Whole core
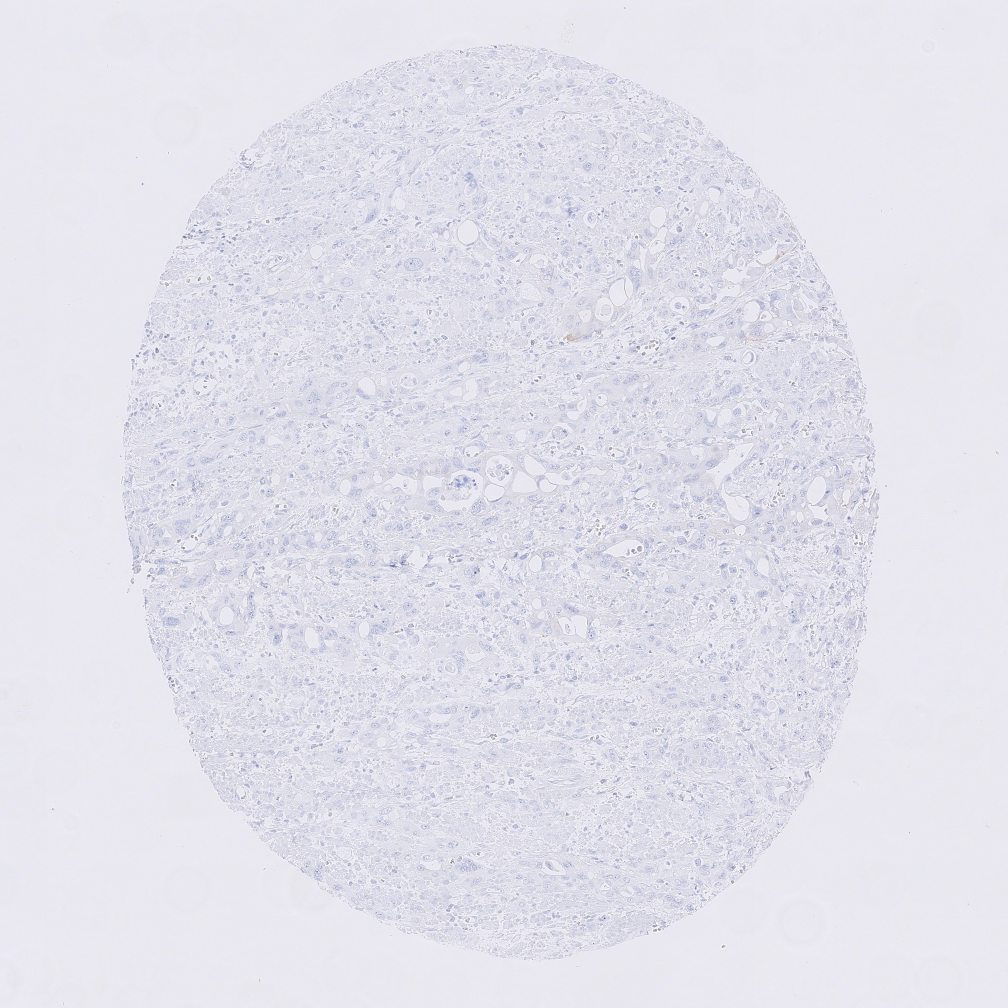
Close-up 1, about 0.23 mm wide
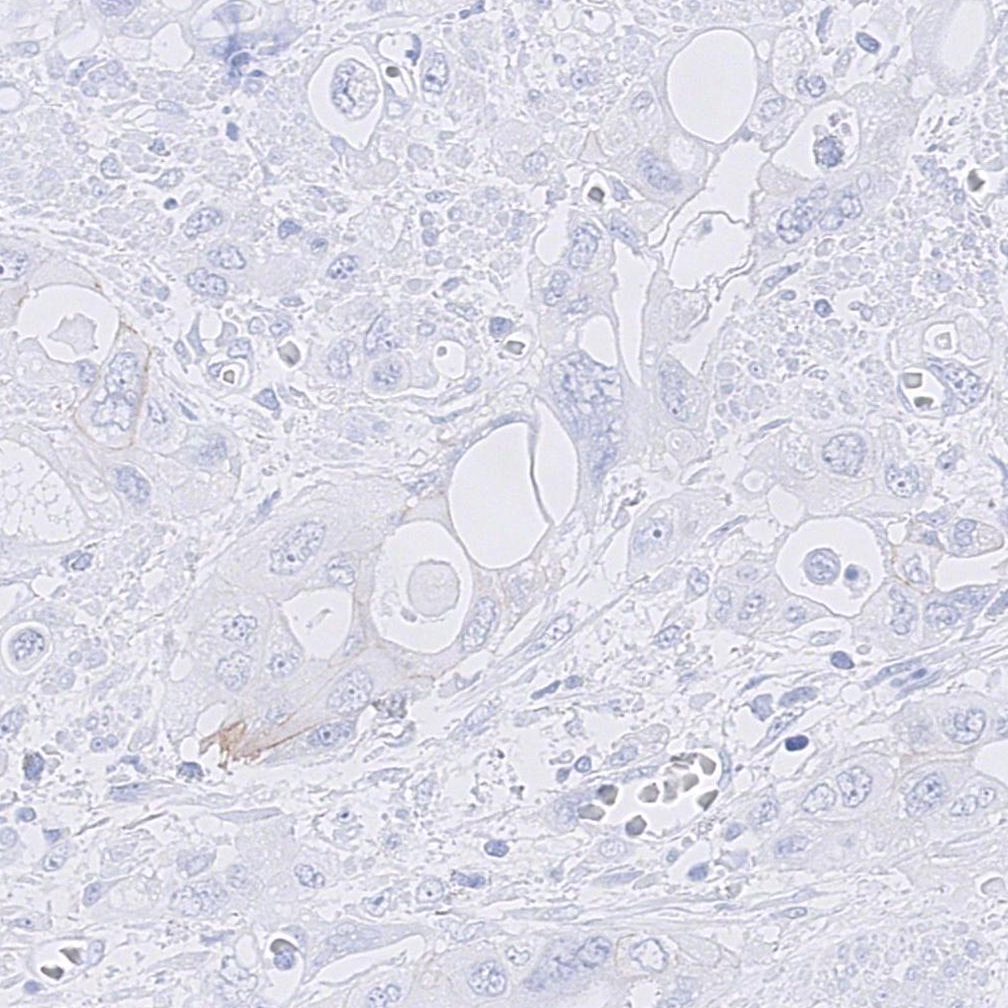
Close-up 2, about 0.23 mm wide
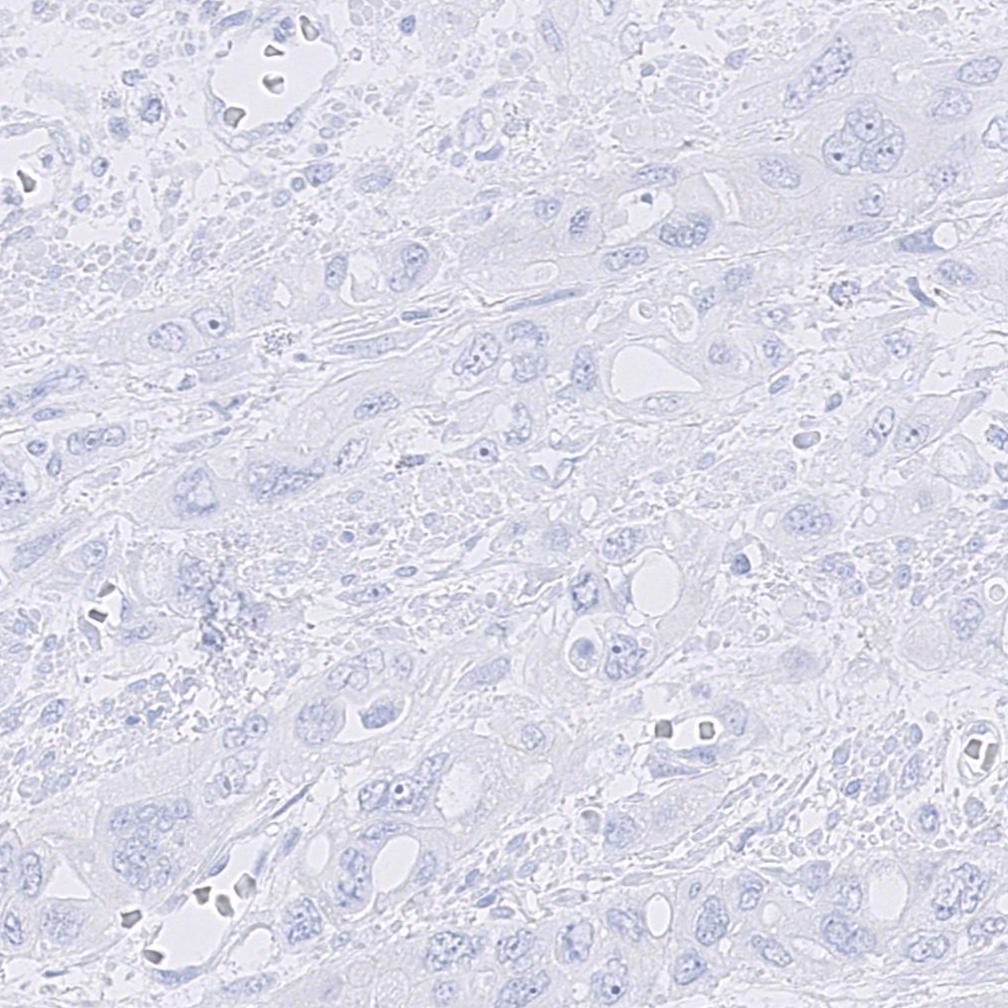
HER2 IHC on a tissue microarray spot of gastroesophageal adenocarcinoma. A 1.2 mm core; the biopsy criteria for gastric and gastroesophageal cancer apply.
IHC score: 0
Interpretation: negative